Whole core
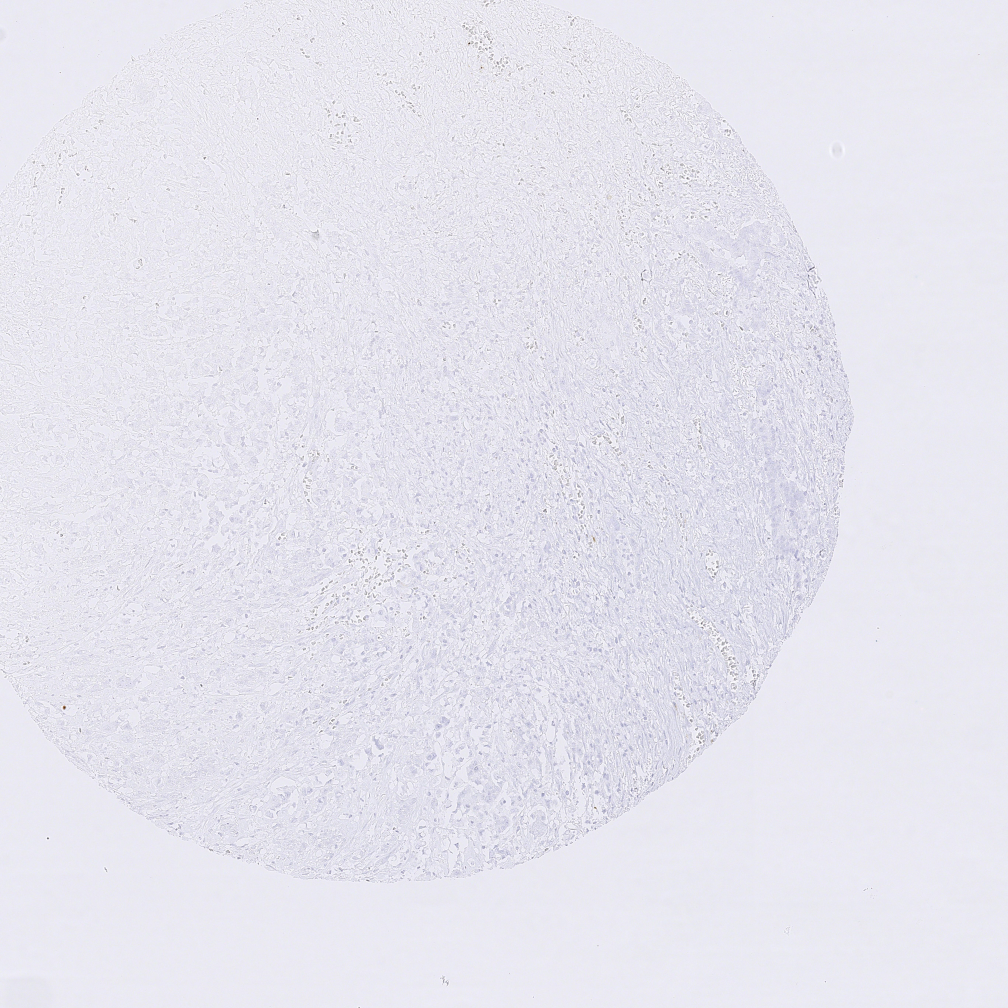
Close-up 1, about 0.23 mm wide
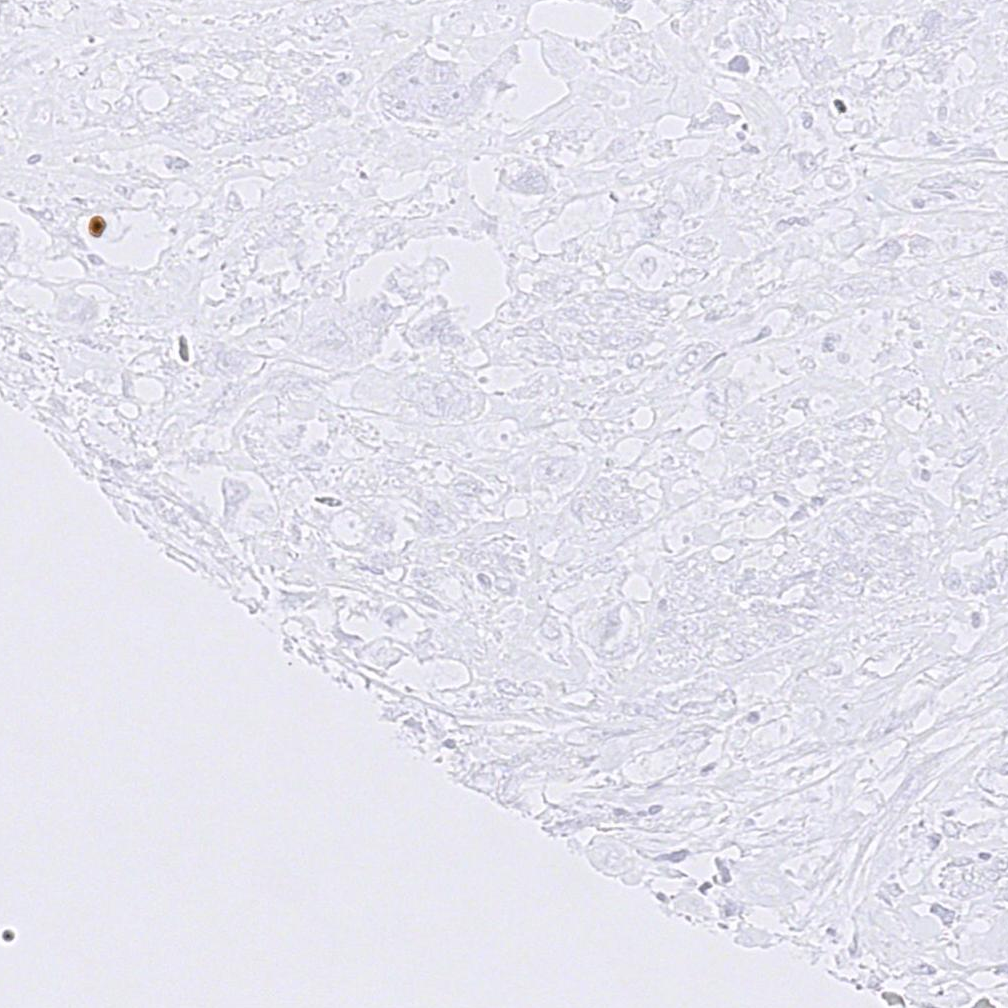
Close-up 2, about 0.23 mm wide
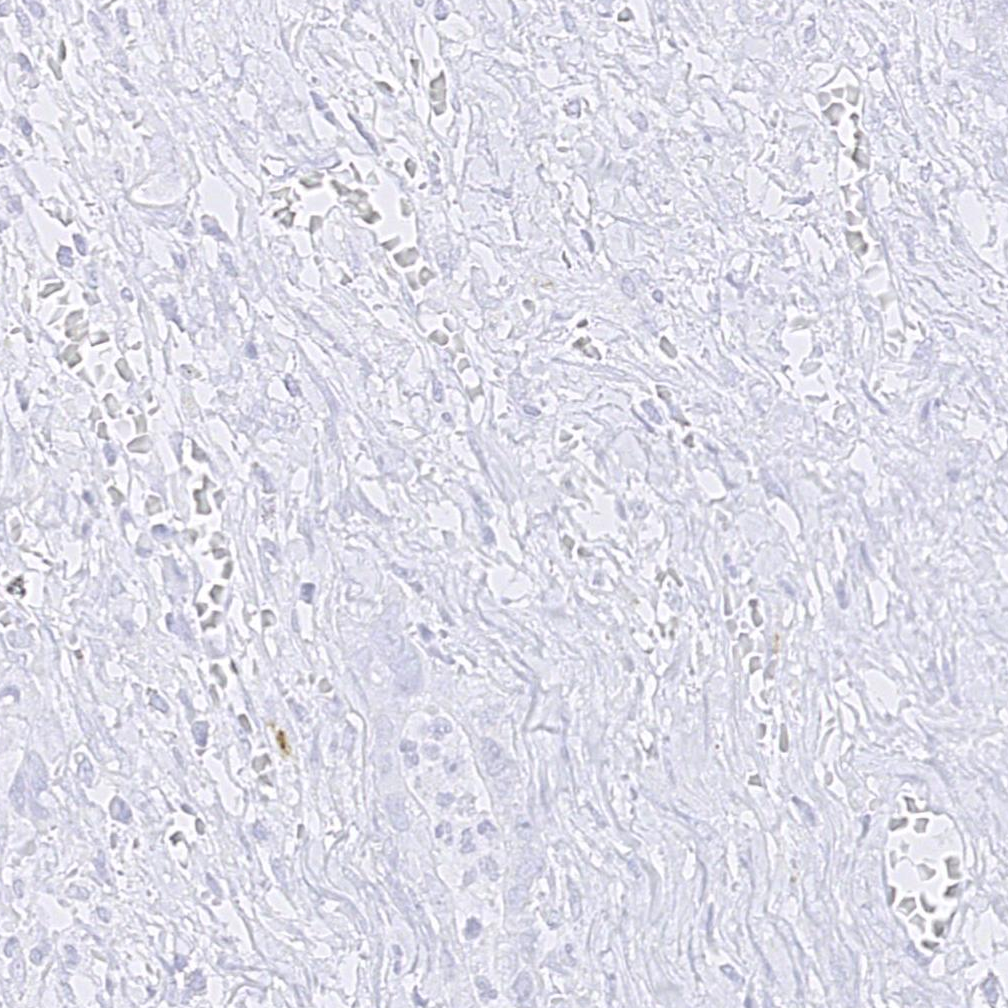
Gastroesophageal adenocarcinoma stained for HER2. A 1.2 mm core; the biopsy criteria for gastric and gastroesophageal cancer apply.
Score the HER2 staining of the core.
HER2 score: 0 (negative).